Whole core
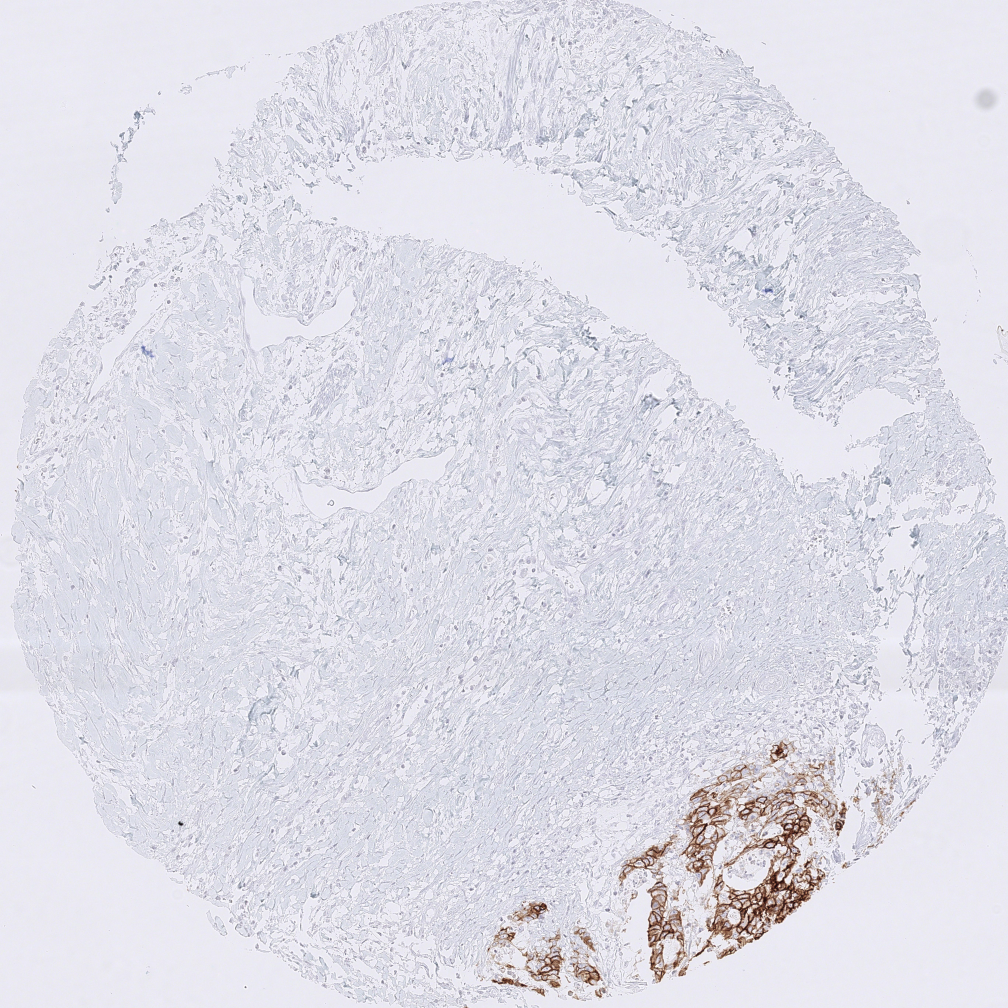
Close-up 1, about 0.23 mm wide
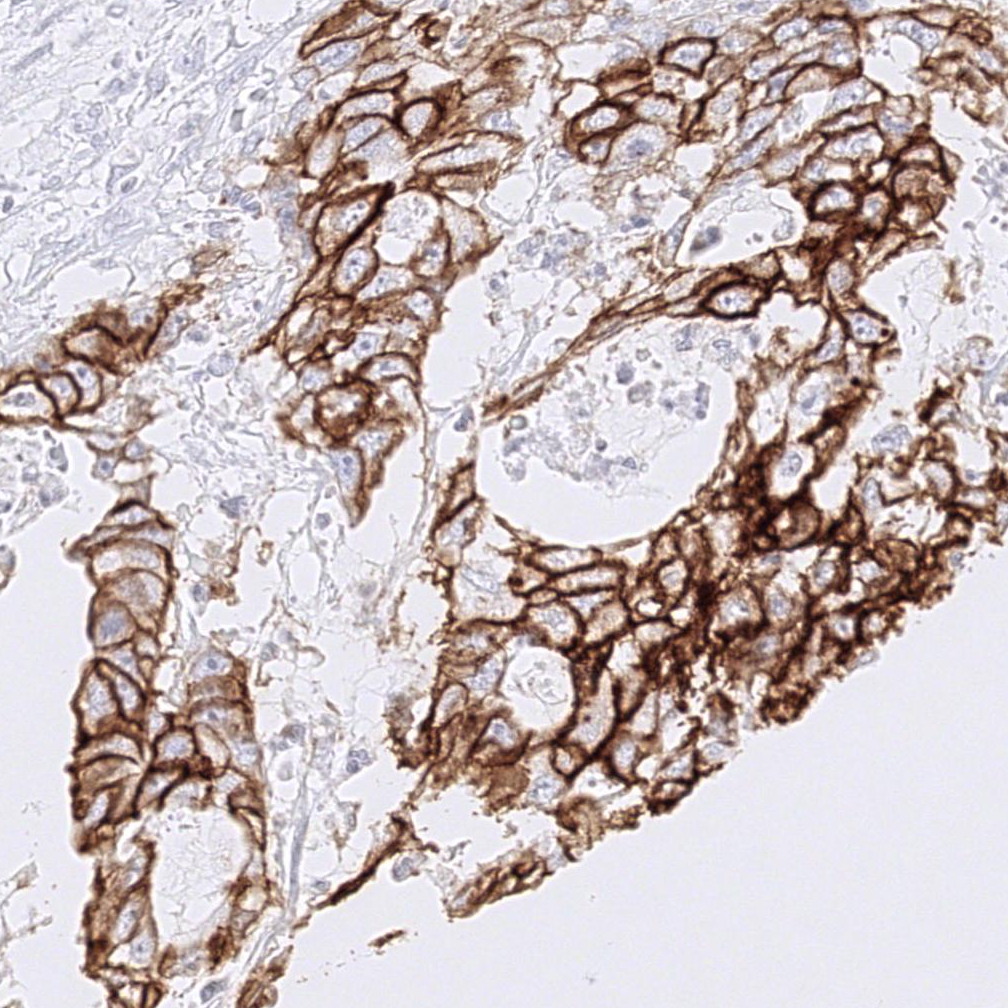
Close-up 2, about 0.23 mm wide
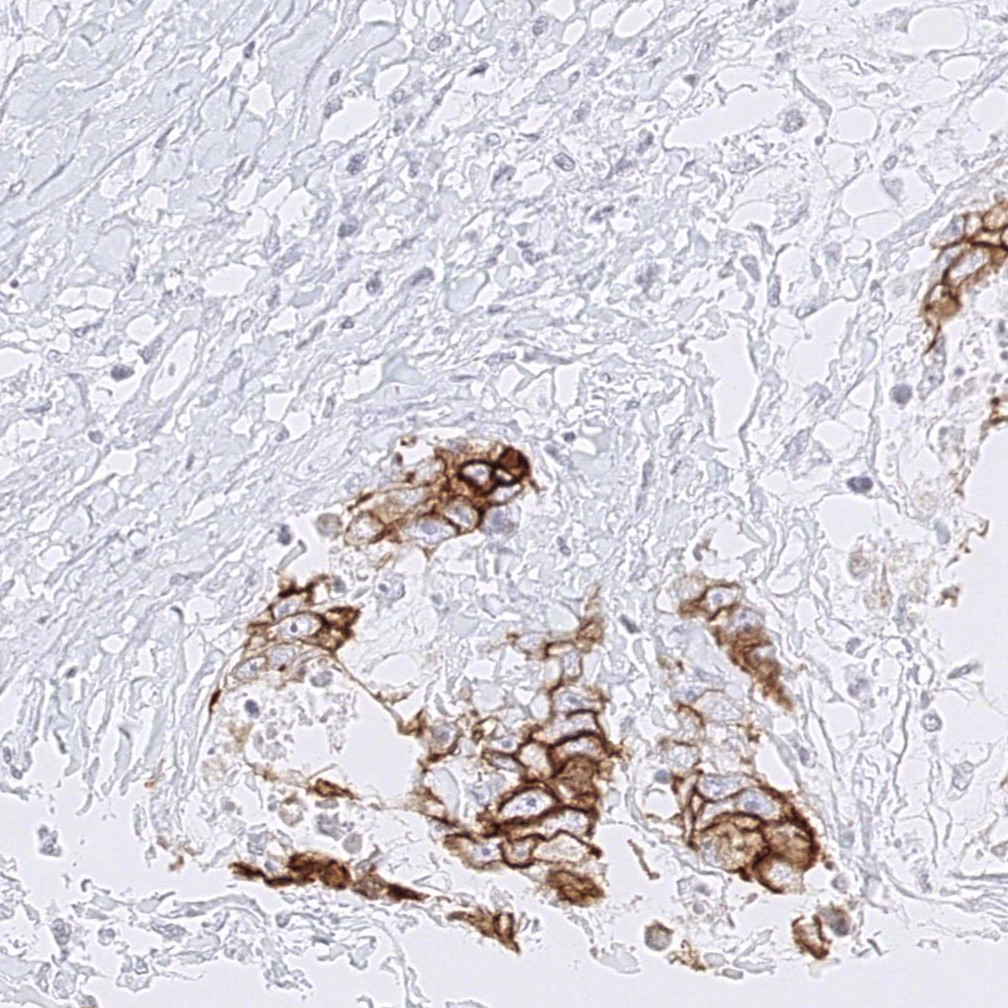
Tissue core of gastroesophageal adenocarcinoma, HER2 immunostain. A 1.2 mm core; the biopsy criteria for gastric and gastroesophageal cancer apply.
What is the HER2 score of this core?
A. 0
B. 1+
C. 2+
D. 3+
D. 3+